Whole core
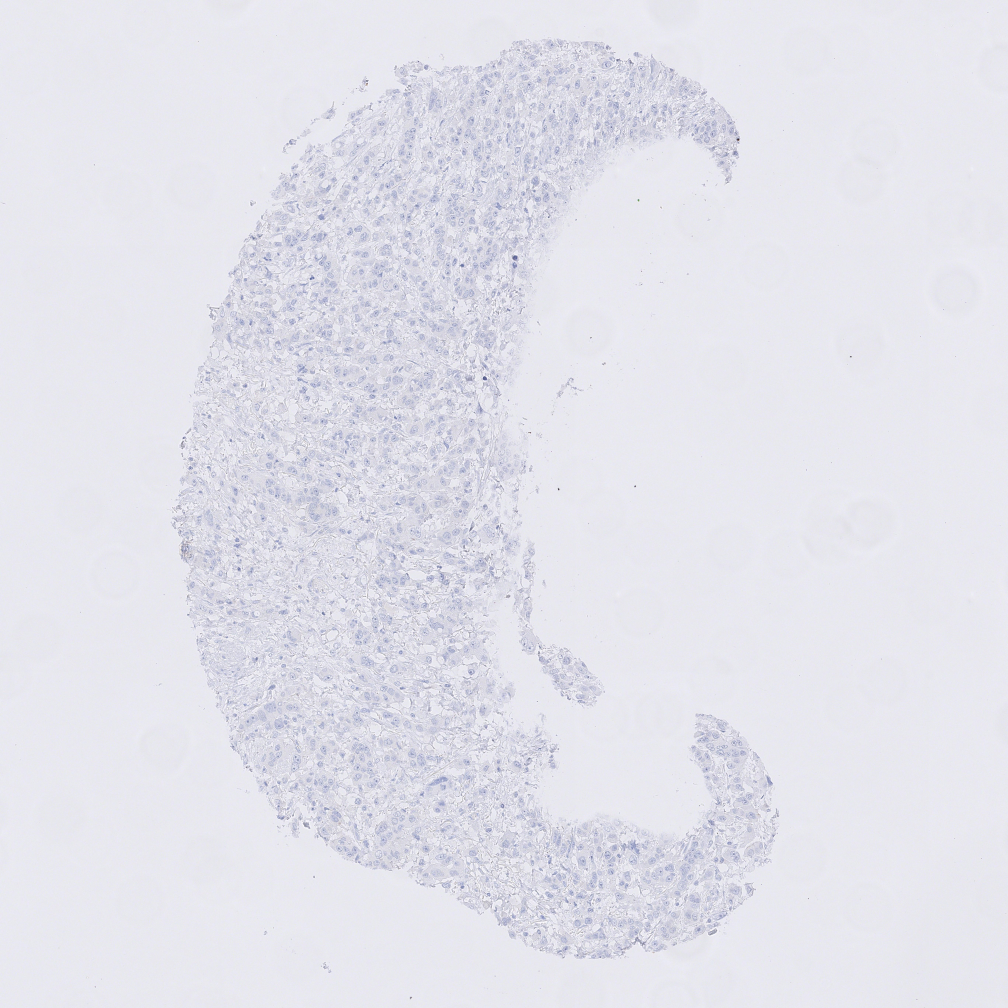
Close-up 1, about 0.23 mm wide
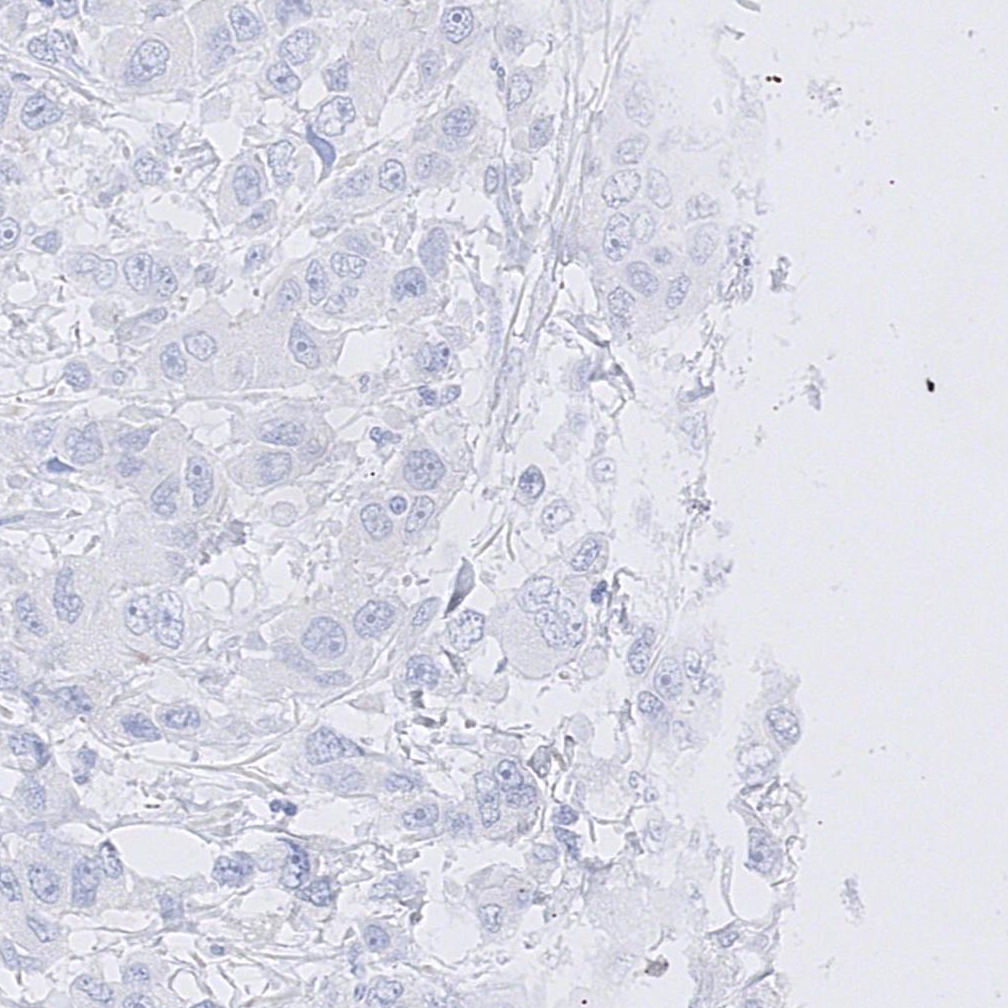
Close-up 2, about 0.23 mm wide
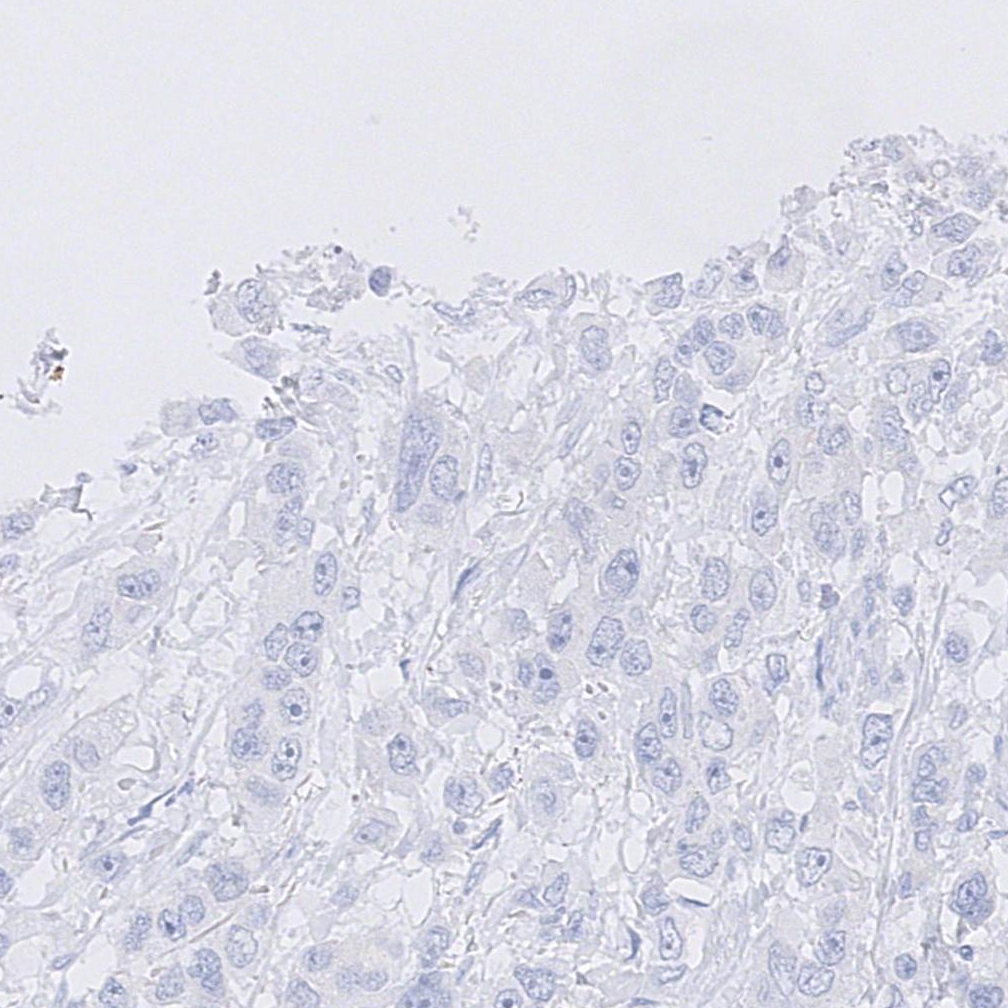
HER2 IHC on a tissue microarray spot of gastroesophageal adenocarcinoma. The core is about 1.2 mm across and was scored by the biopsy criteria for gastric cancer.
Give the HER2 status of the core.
HER2 status: negative.